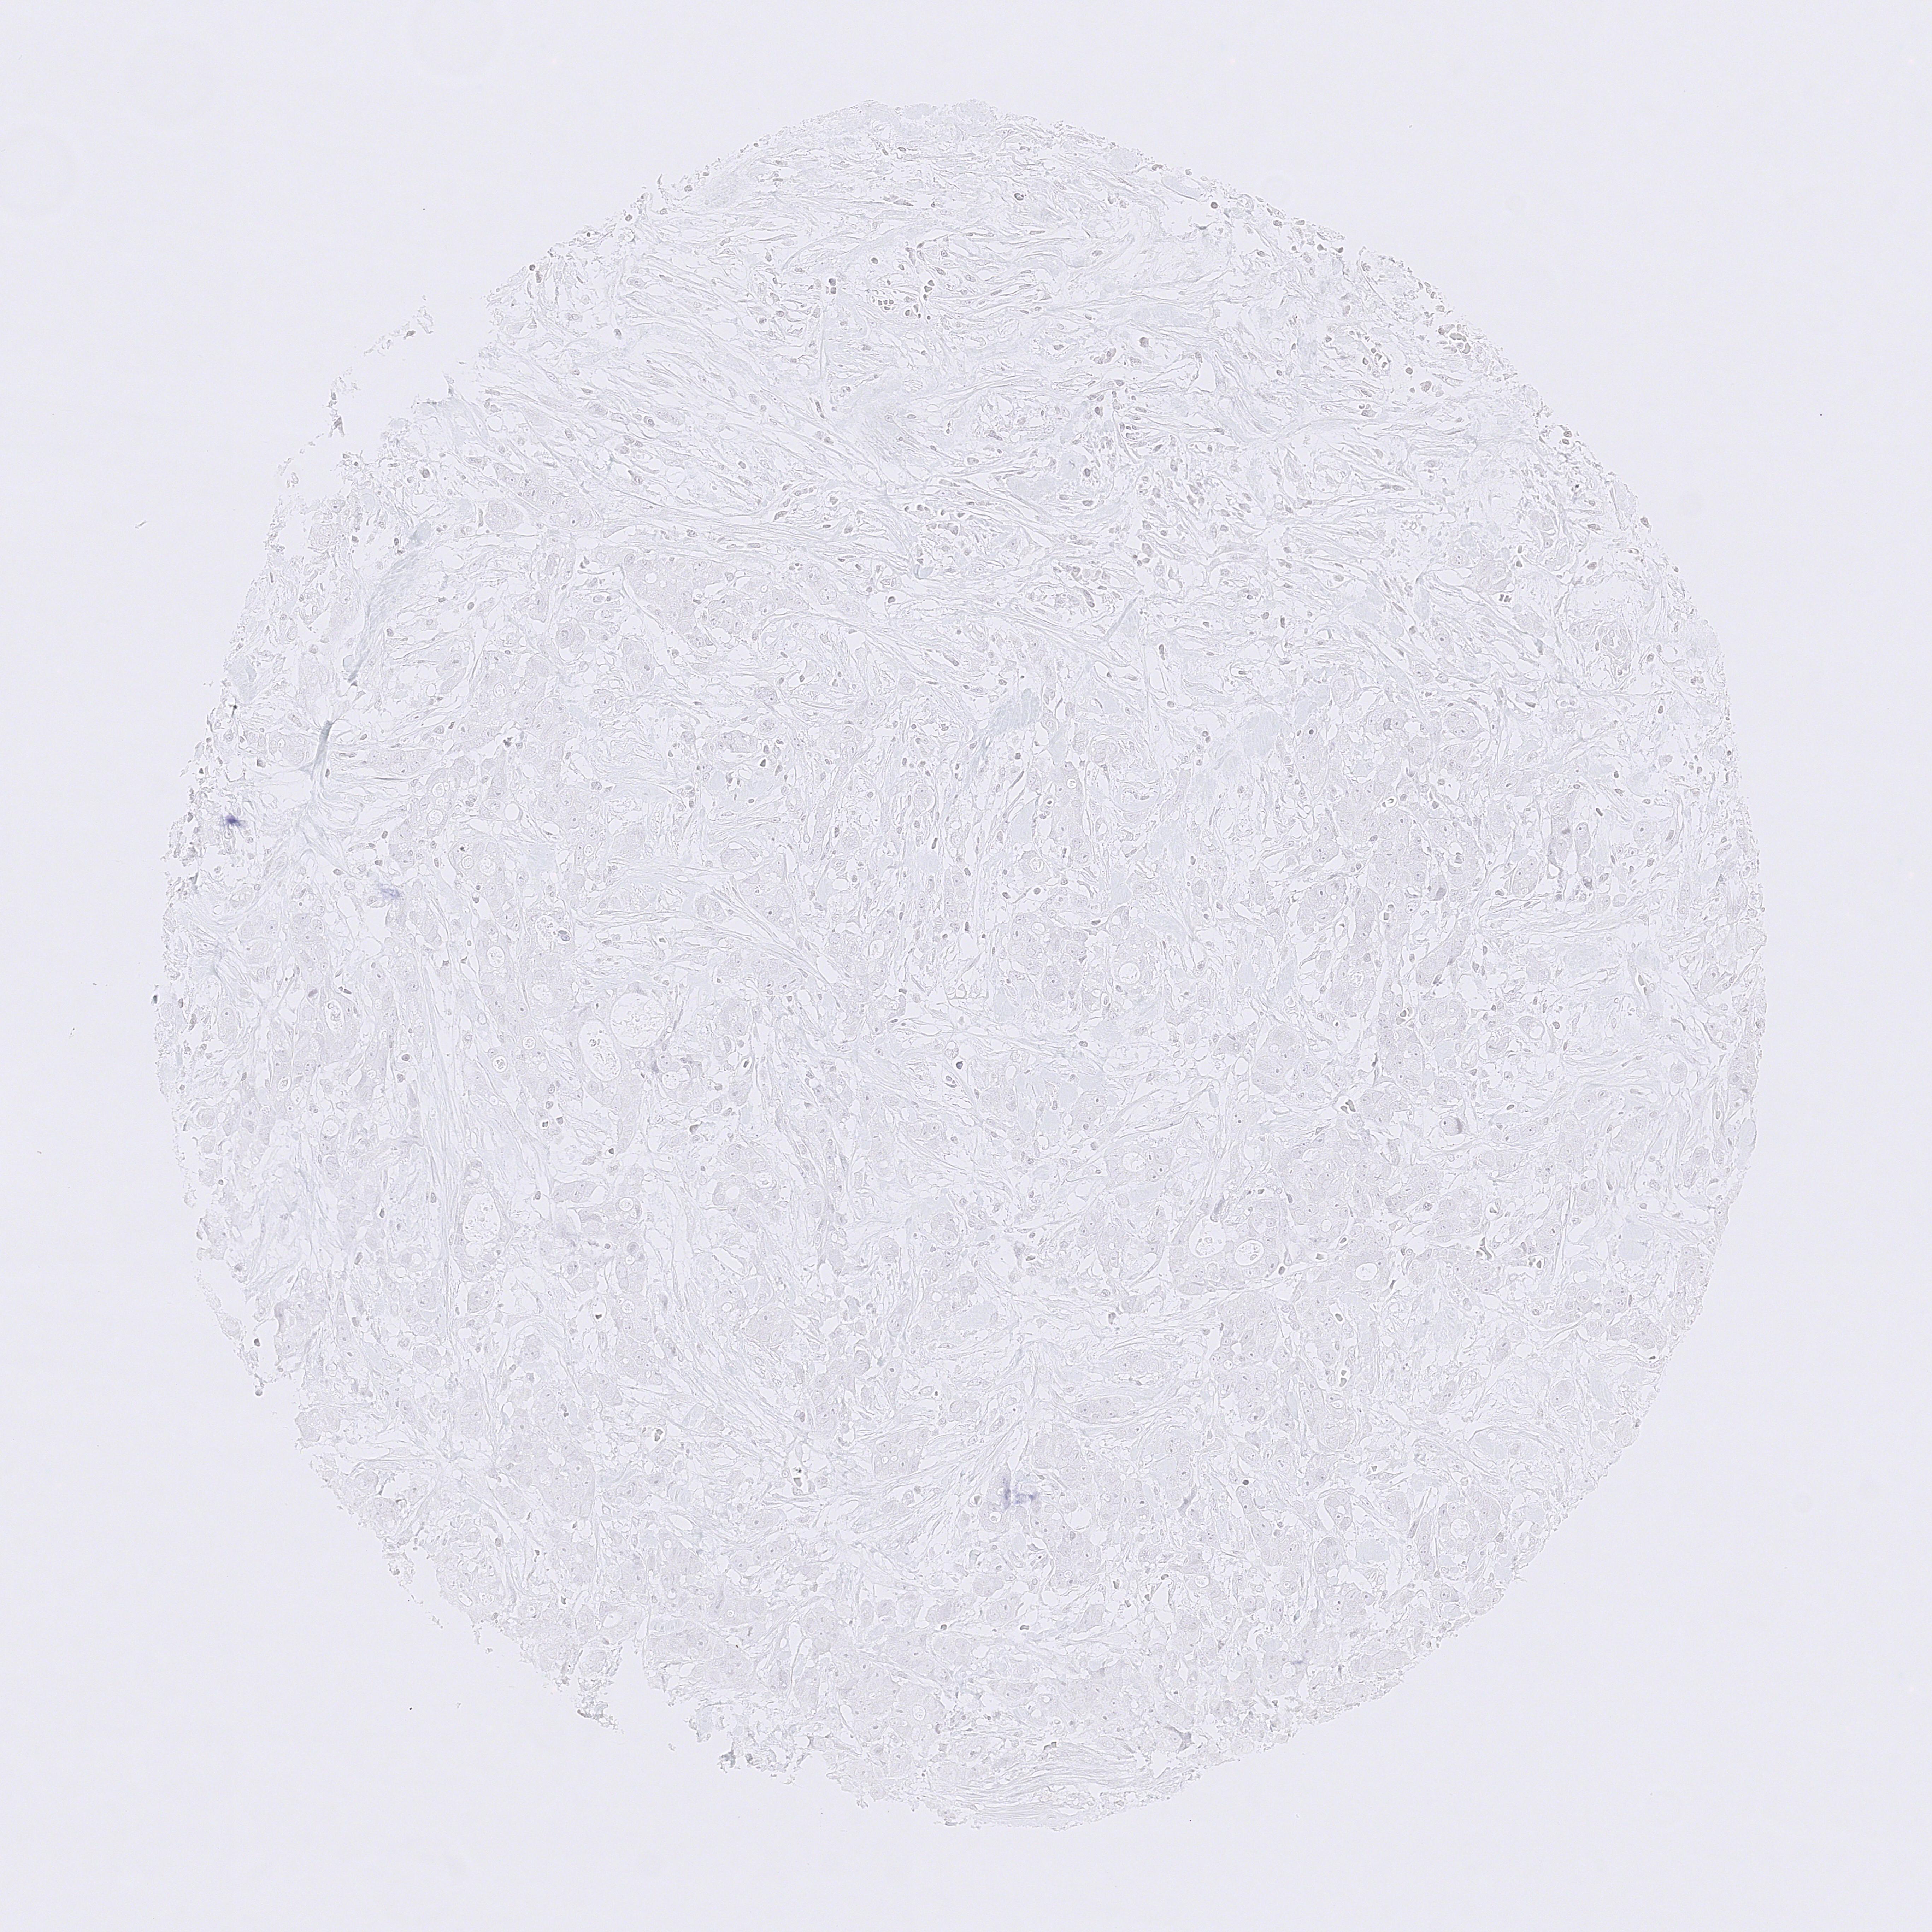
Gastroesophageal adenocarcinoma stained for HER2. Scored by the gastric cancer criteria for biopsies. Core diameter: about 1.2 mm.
HER2 score: 0
Interpretation: negative